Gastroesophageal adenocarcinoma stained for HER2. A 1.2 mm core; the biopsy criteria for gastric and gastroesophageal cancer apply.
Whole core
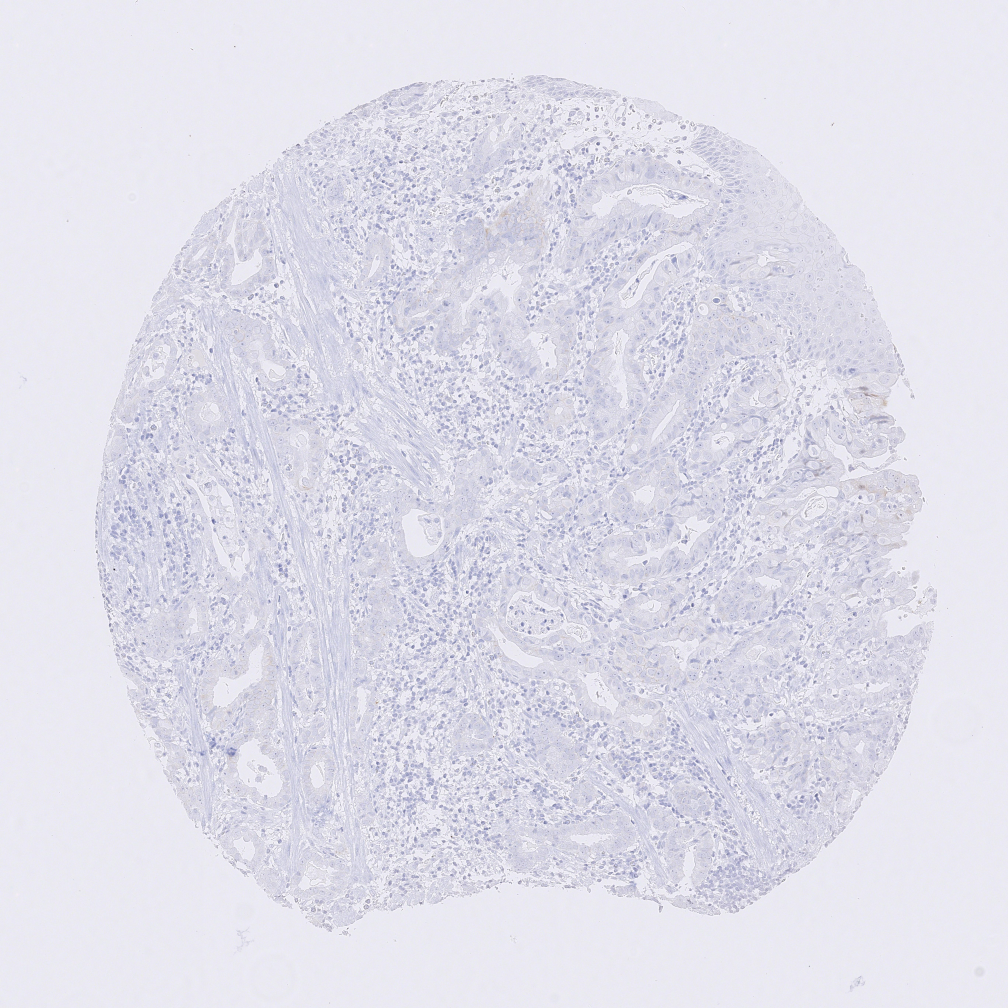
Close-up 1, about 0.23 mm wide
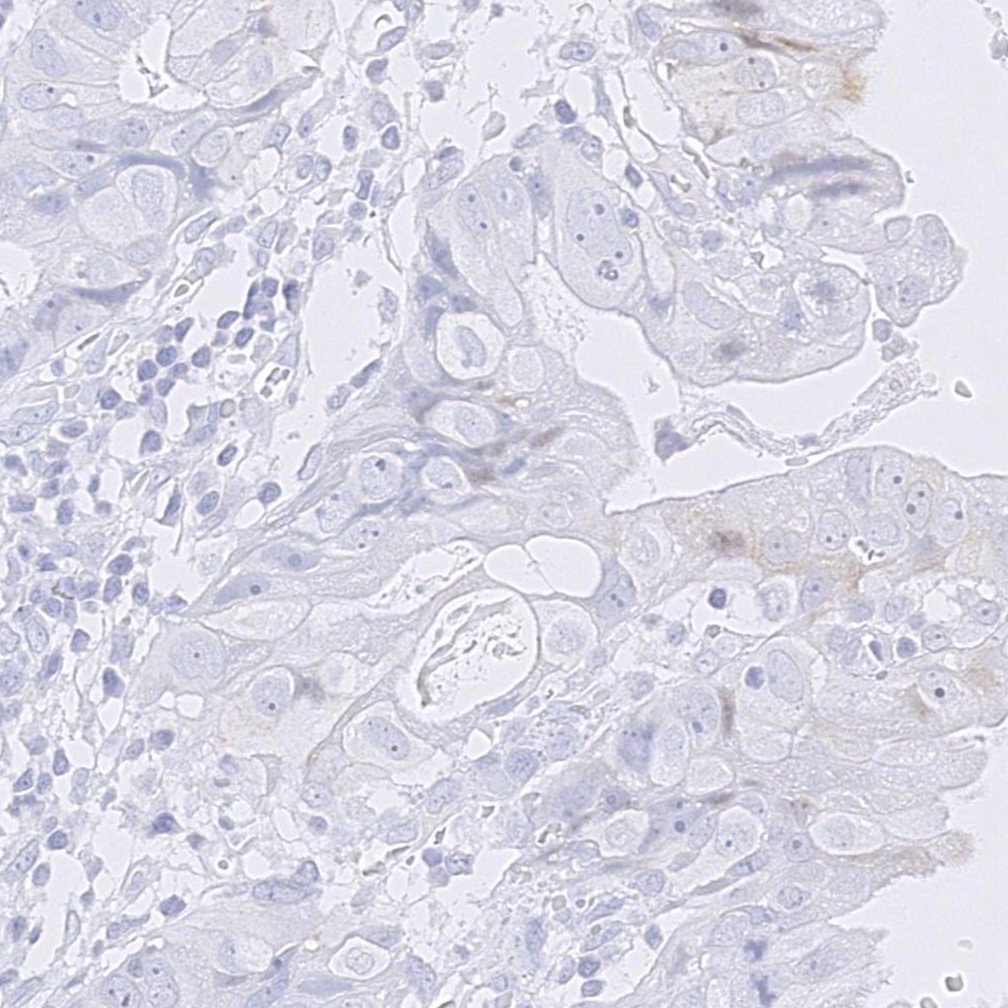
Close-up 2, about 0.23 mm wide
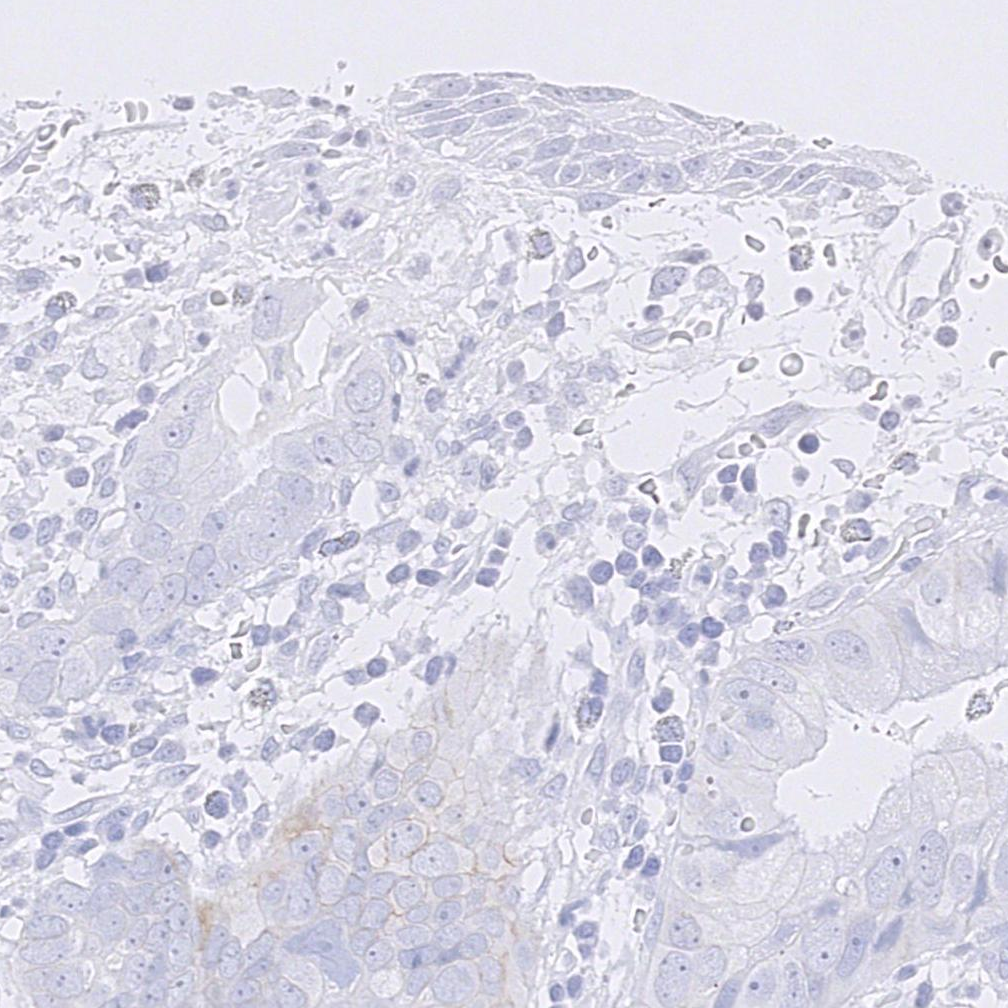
IHC score: 0
Interpretation: negative